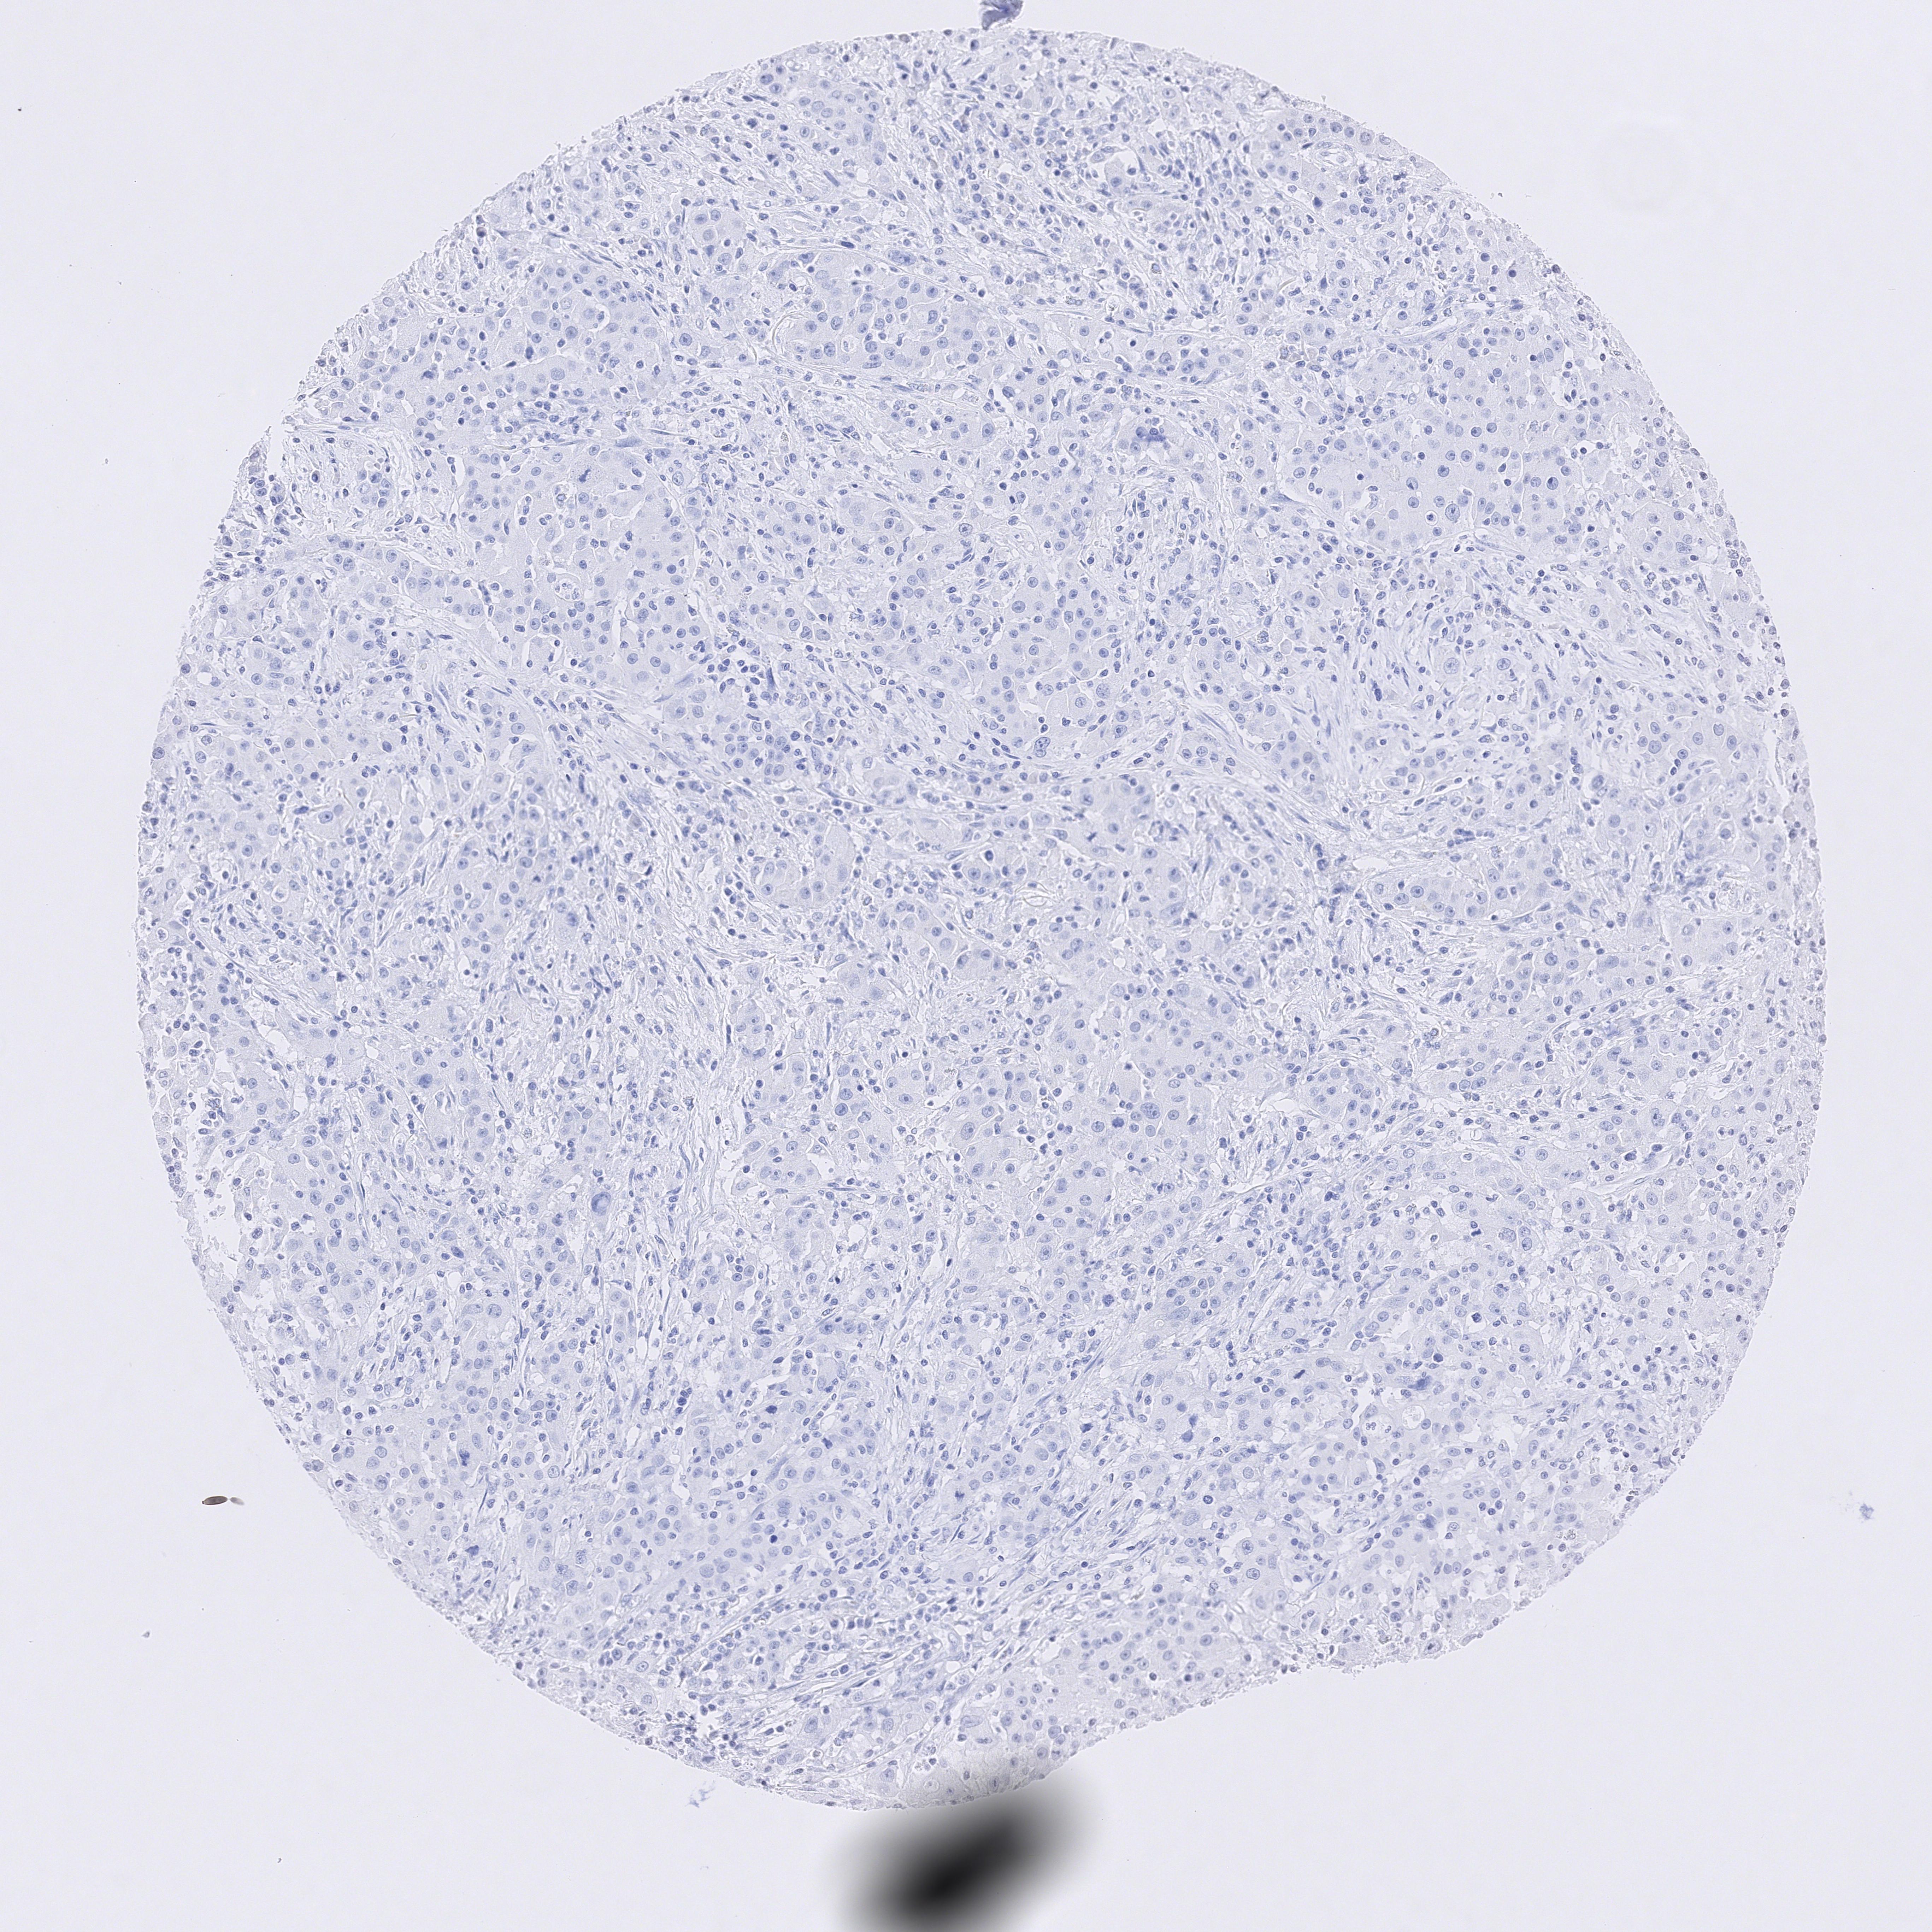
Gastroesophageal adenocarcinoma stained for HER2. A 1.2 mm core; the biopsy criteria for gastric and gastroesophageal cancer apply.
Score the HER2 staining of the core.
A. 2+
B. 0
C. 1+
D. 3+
B. 0